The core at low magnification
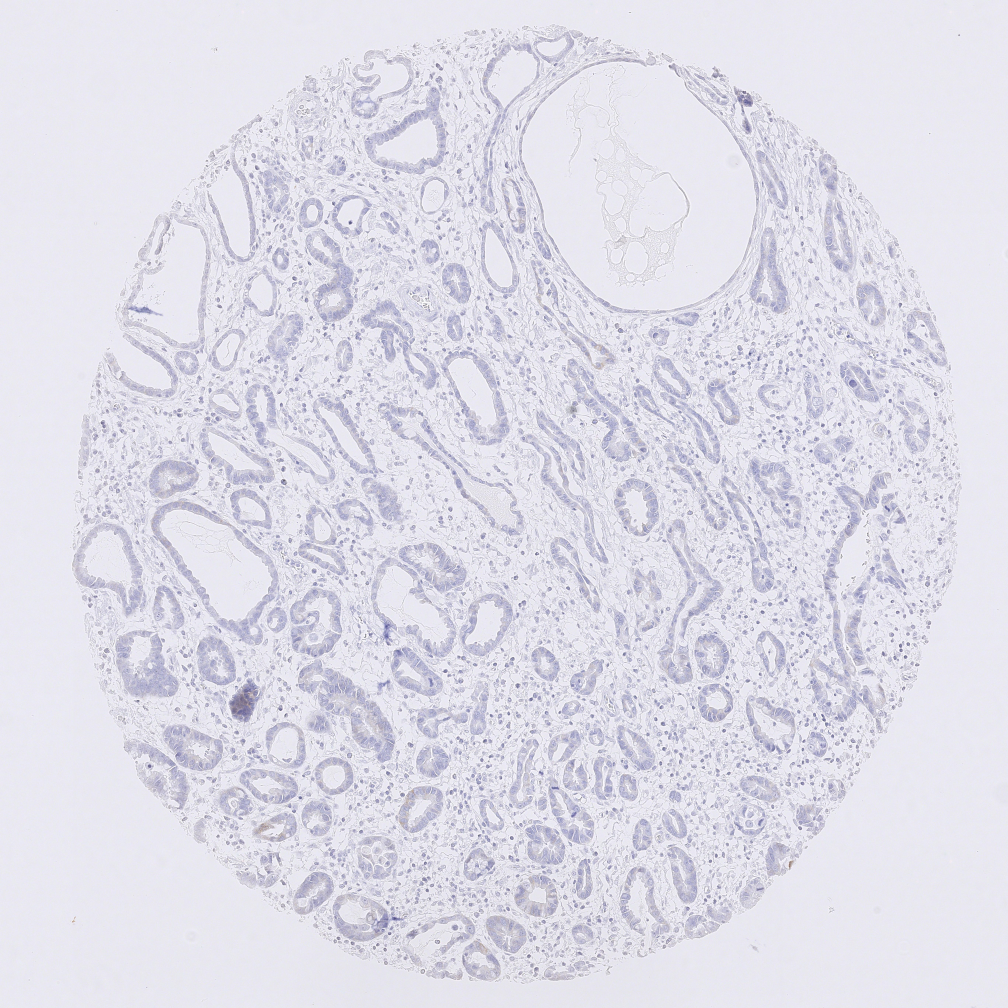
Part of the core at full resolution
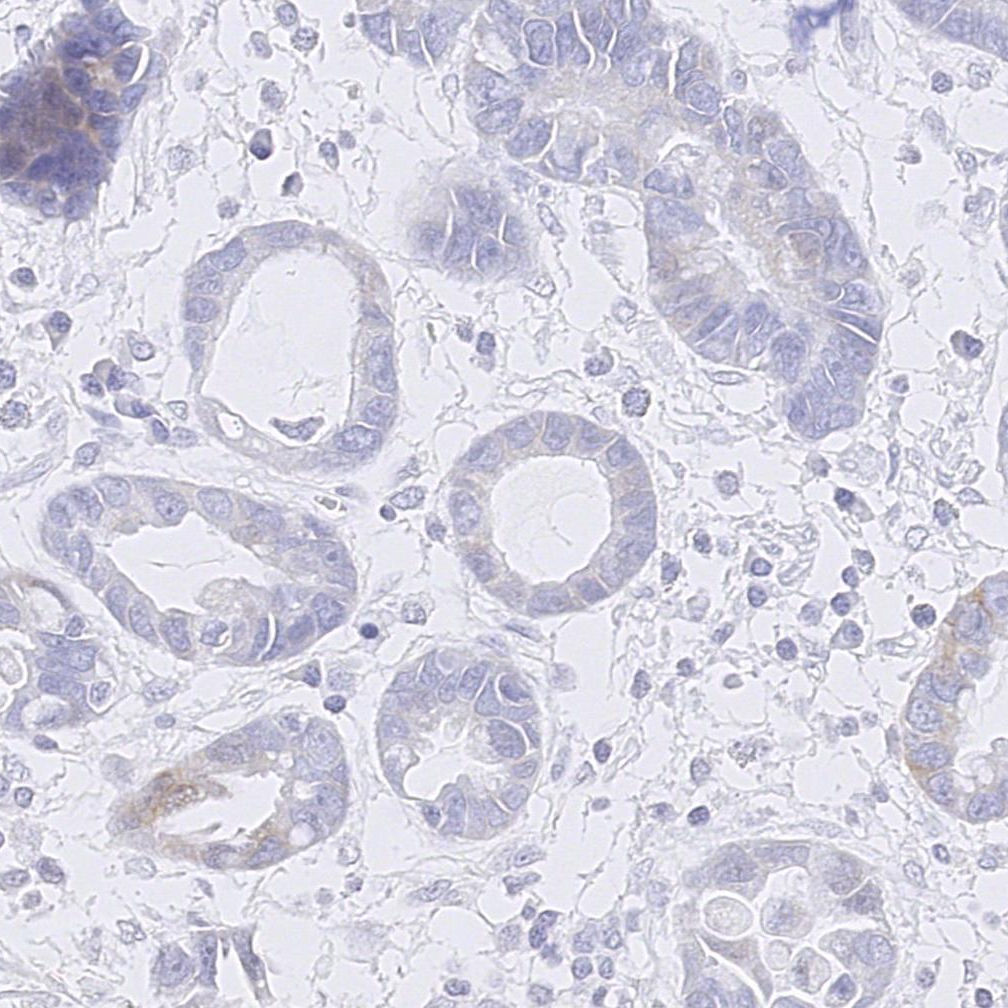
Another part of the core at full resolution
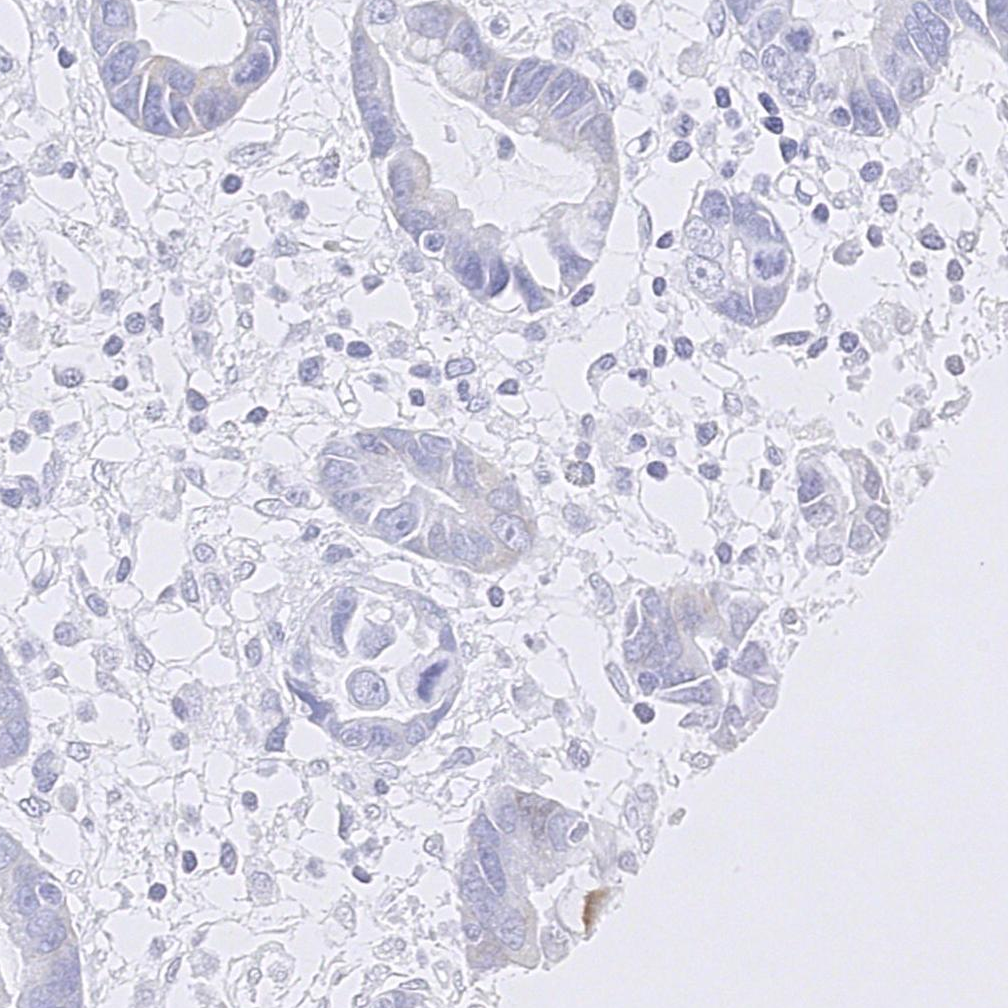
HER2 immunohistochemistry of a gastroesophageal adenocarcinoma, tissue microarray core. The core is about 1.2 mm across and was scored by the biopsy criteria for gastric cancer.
HER2 score: 0
Interpretation: negative